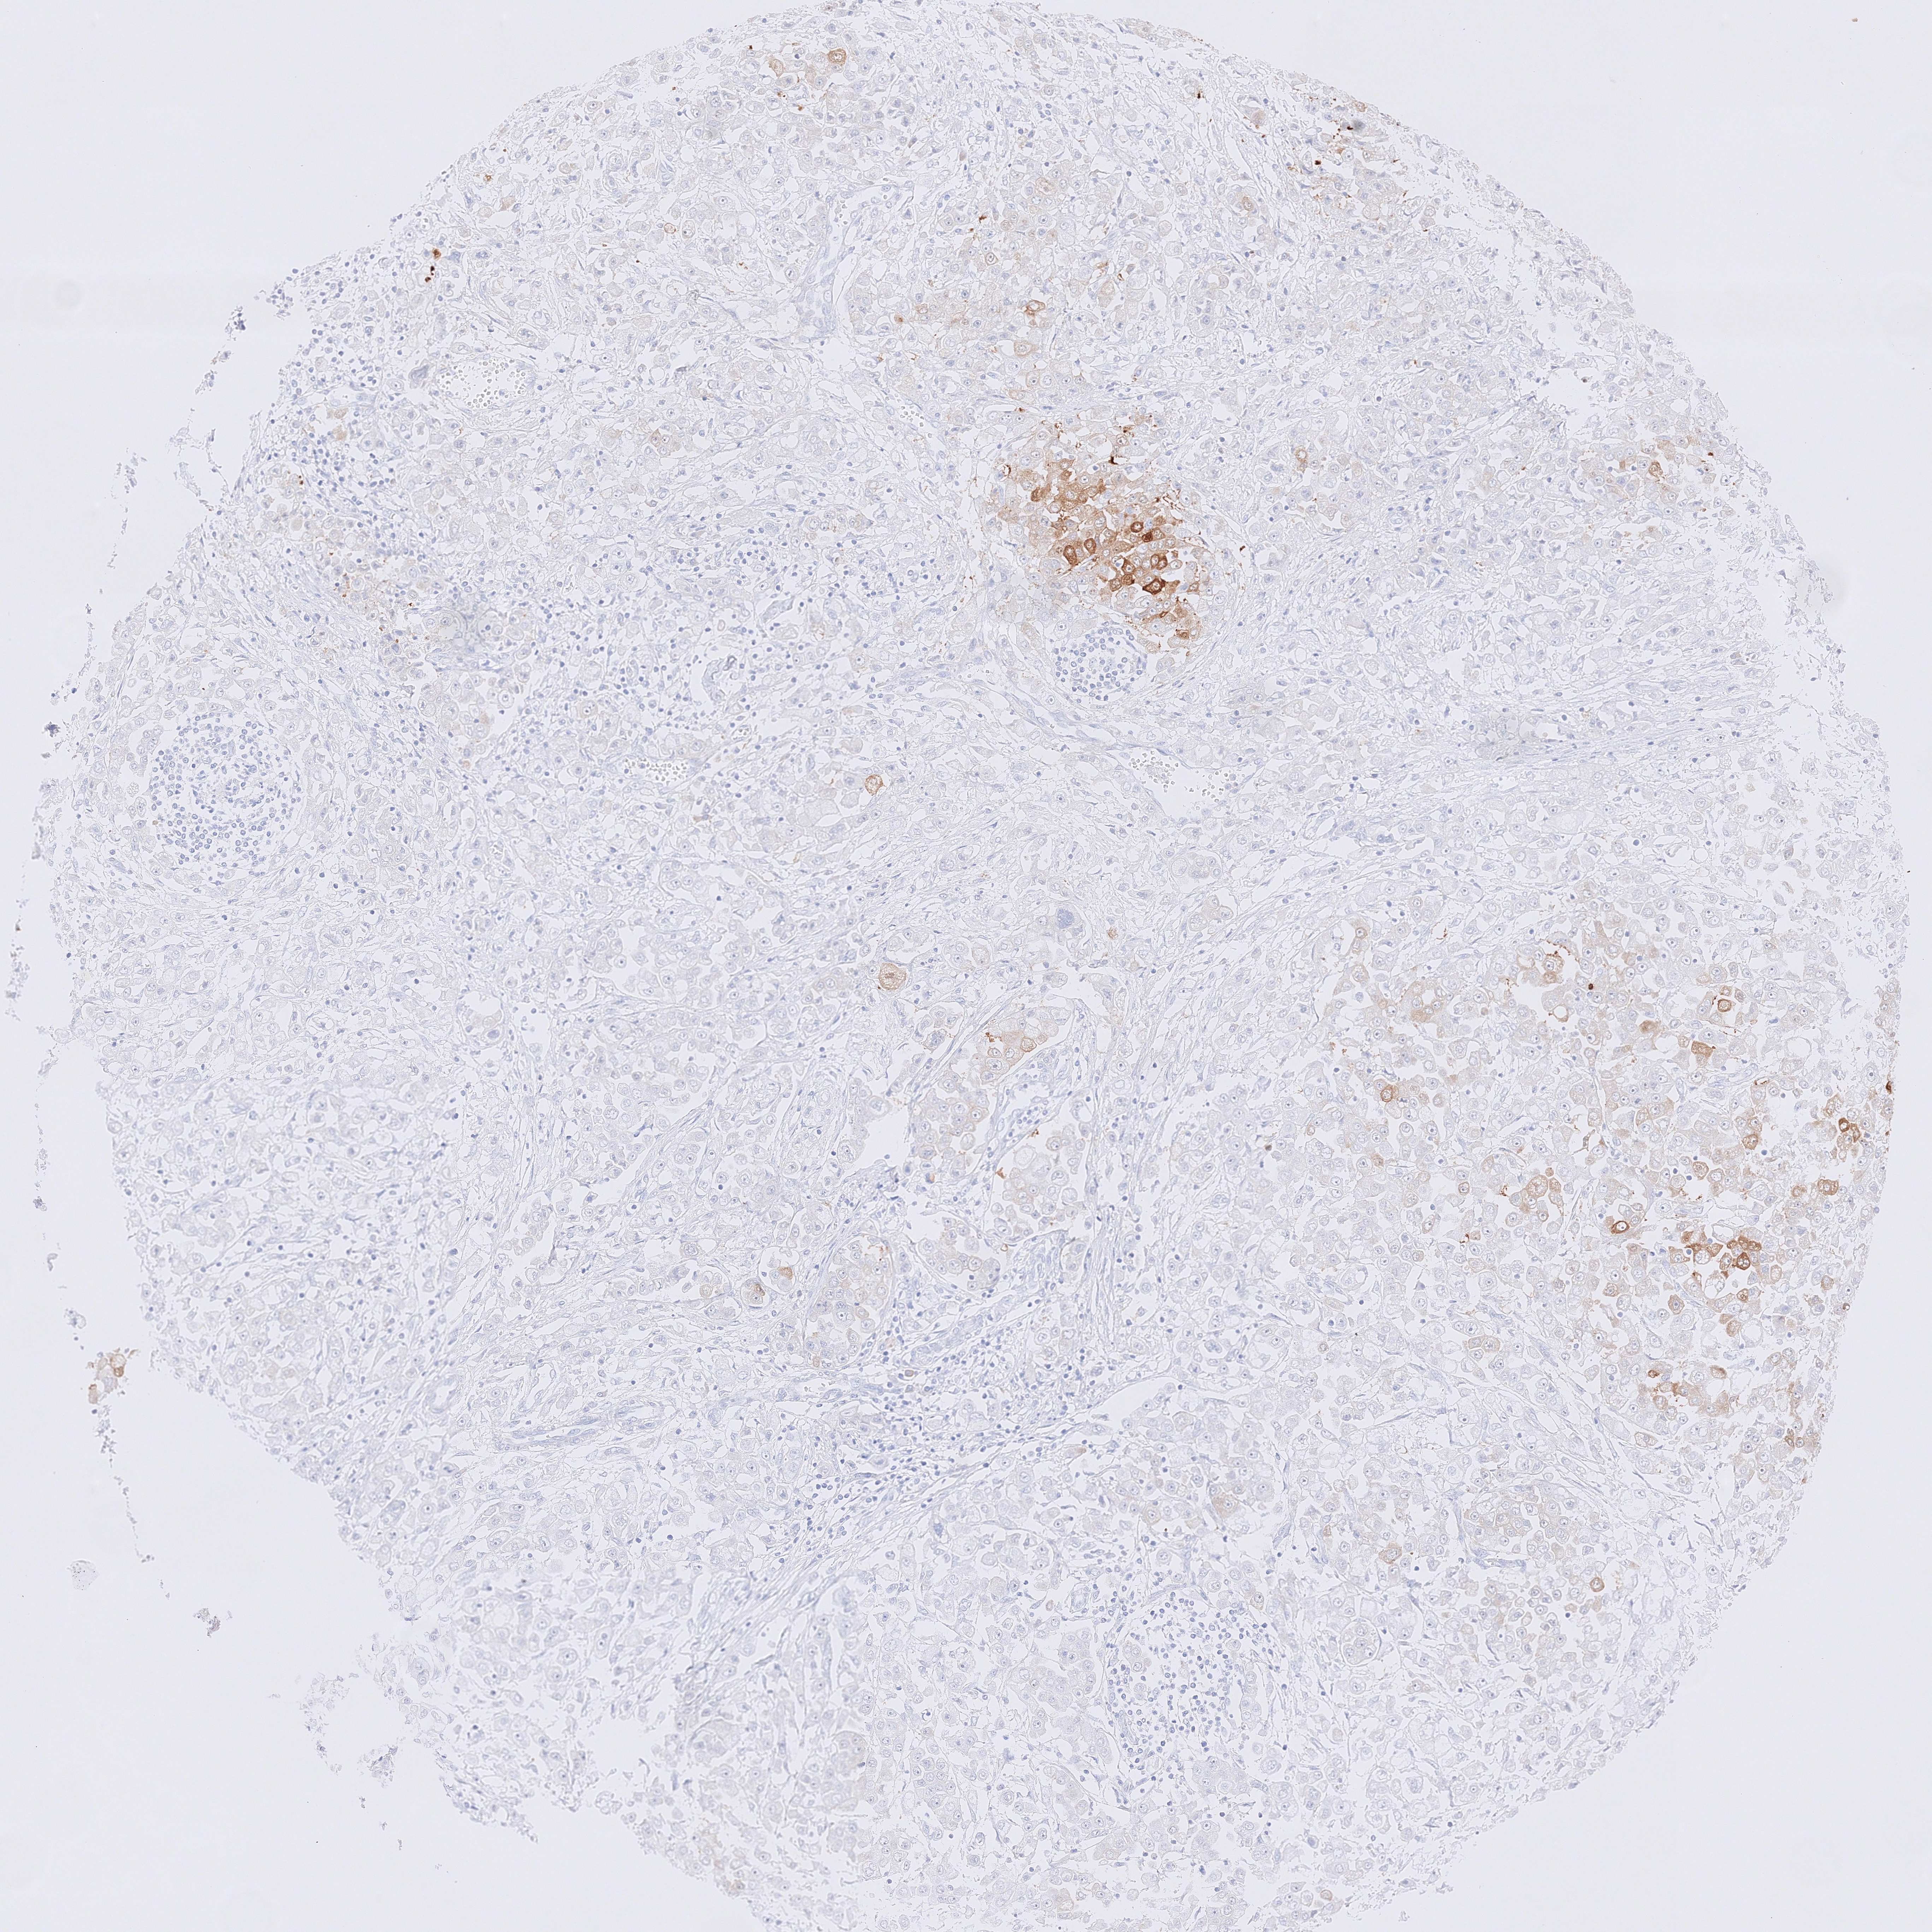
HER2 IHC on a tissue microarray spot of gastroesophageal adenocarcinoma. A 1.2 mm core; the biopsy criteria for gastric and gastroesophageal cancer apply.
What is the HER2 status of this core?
The core is HER2-negative.